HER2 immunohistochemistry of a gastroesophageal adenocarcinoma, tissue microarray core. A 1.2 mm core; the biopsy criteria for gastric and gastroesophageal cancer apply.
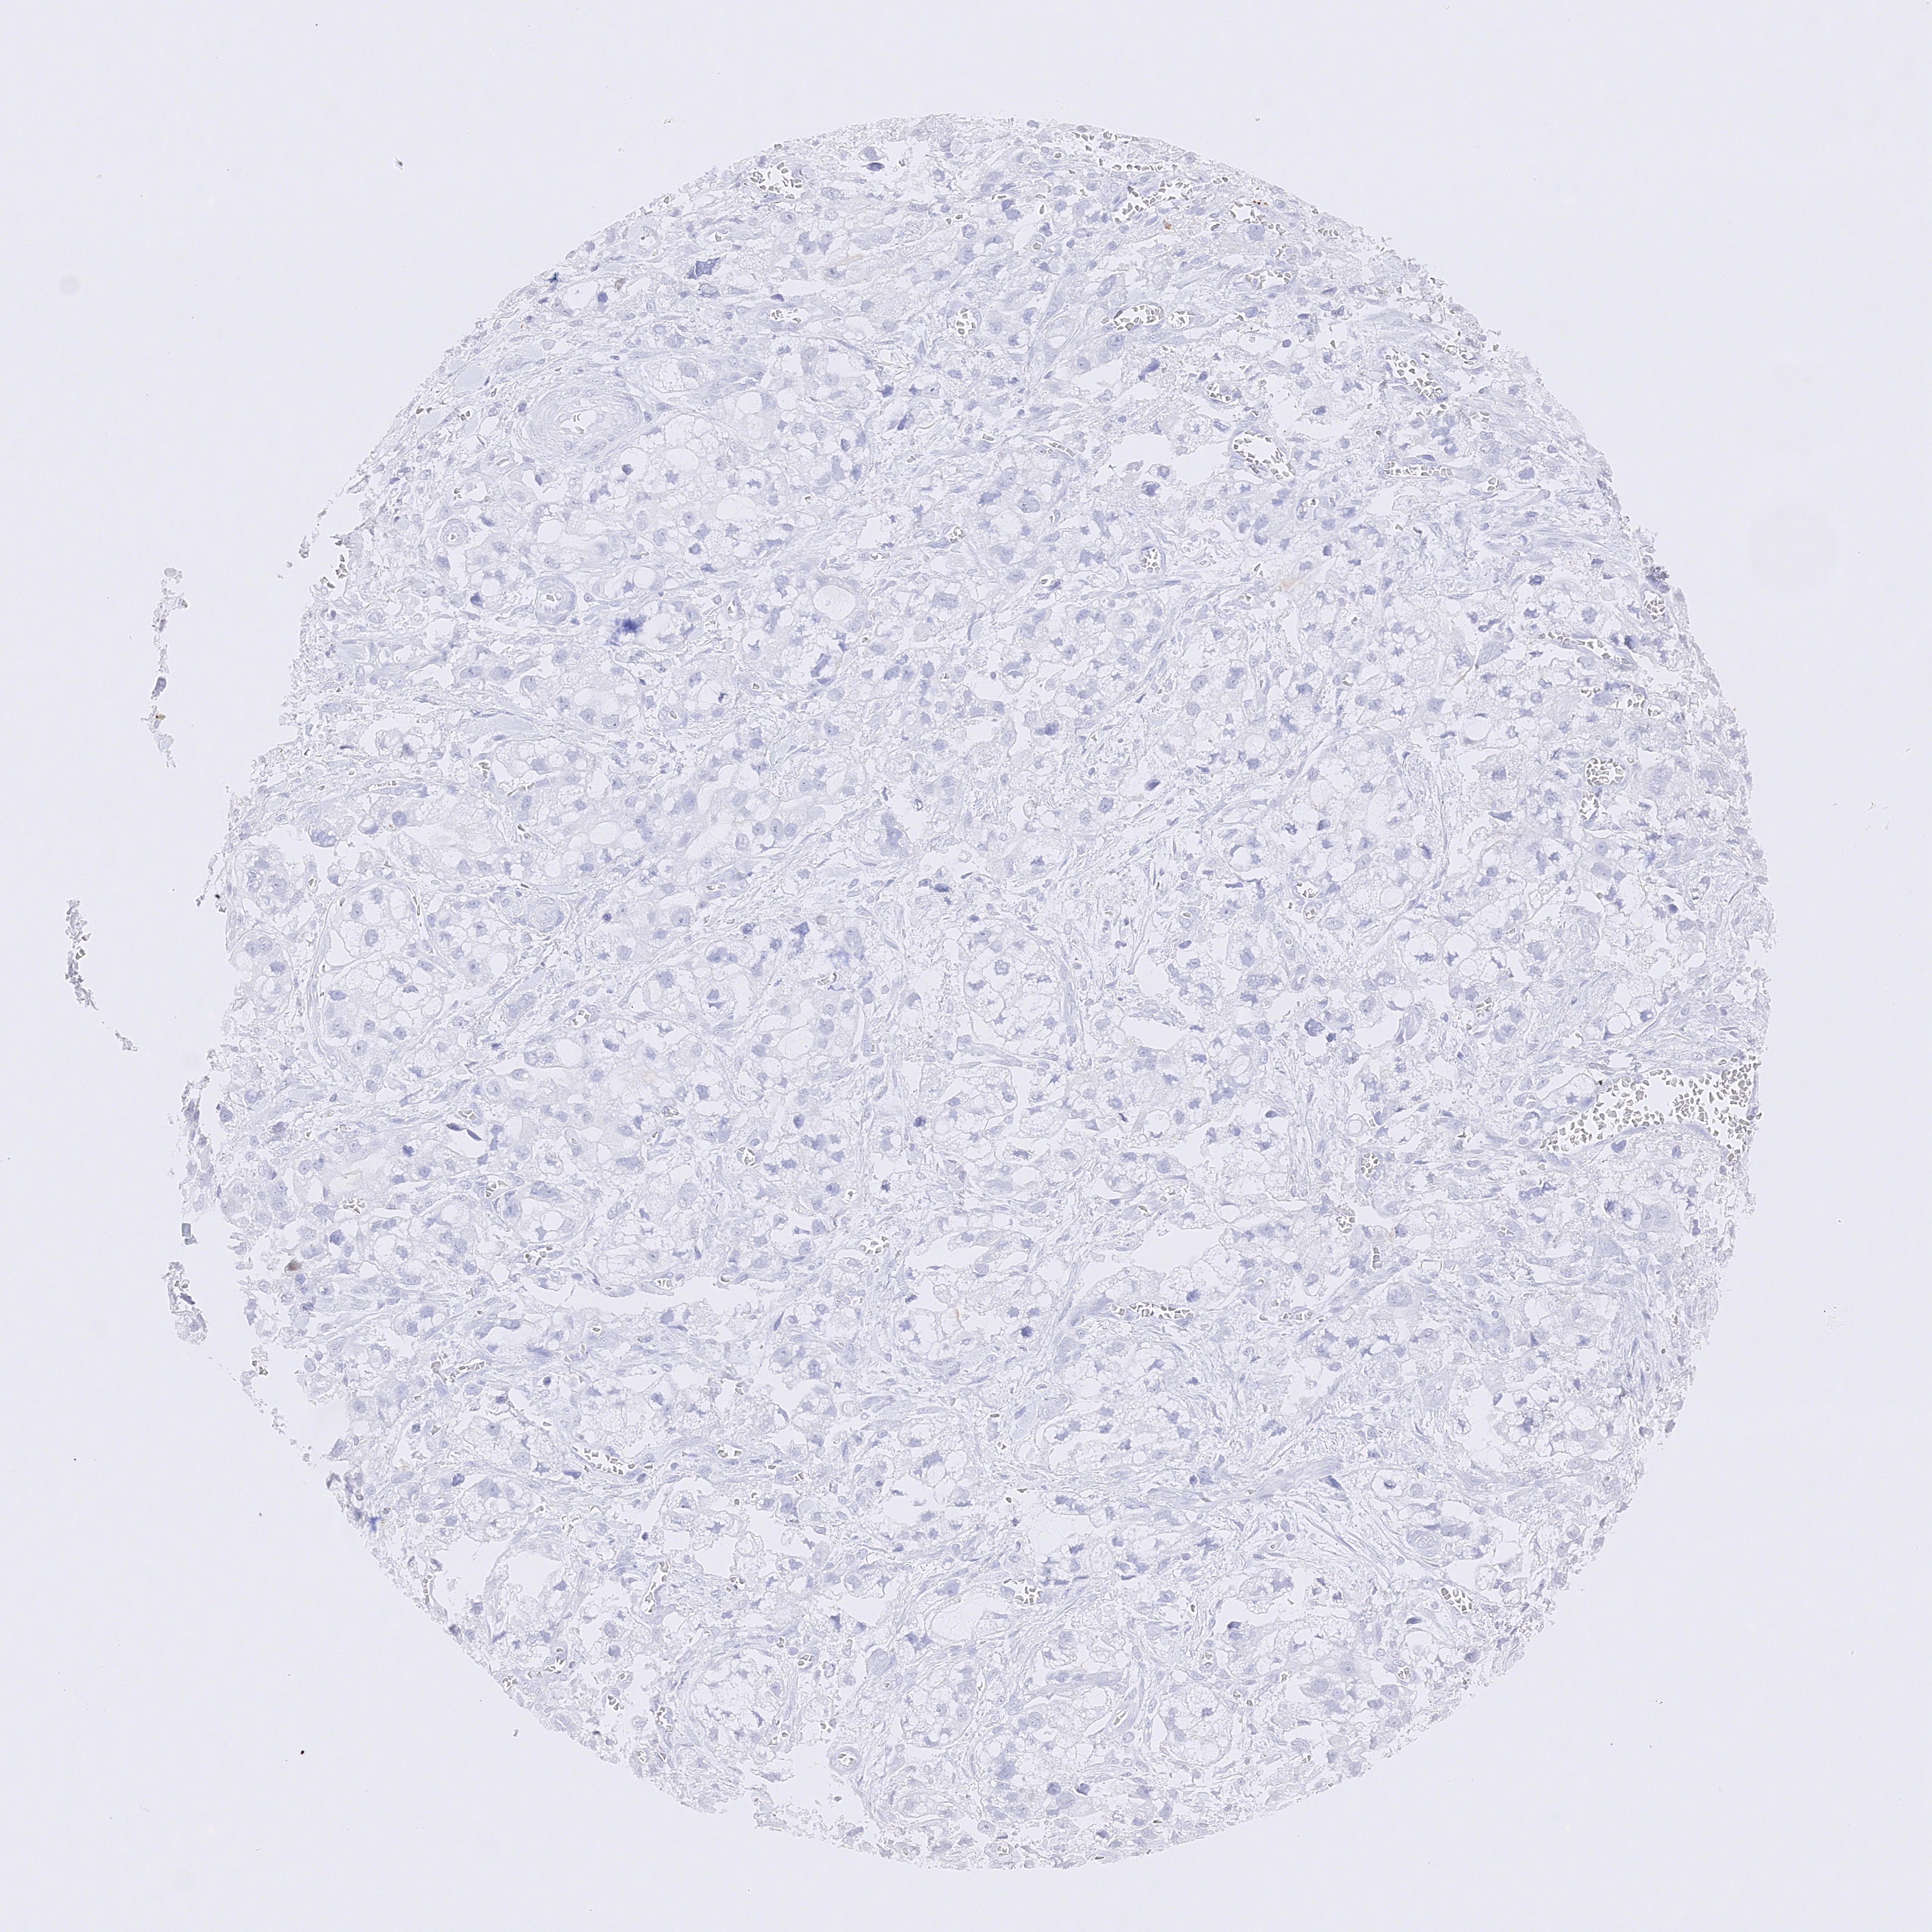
HER2 IHC score: 0
Interpretation: negative